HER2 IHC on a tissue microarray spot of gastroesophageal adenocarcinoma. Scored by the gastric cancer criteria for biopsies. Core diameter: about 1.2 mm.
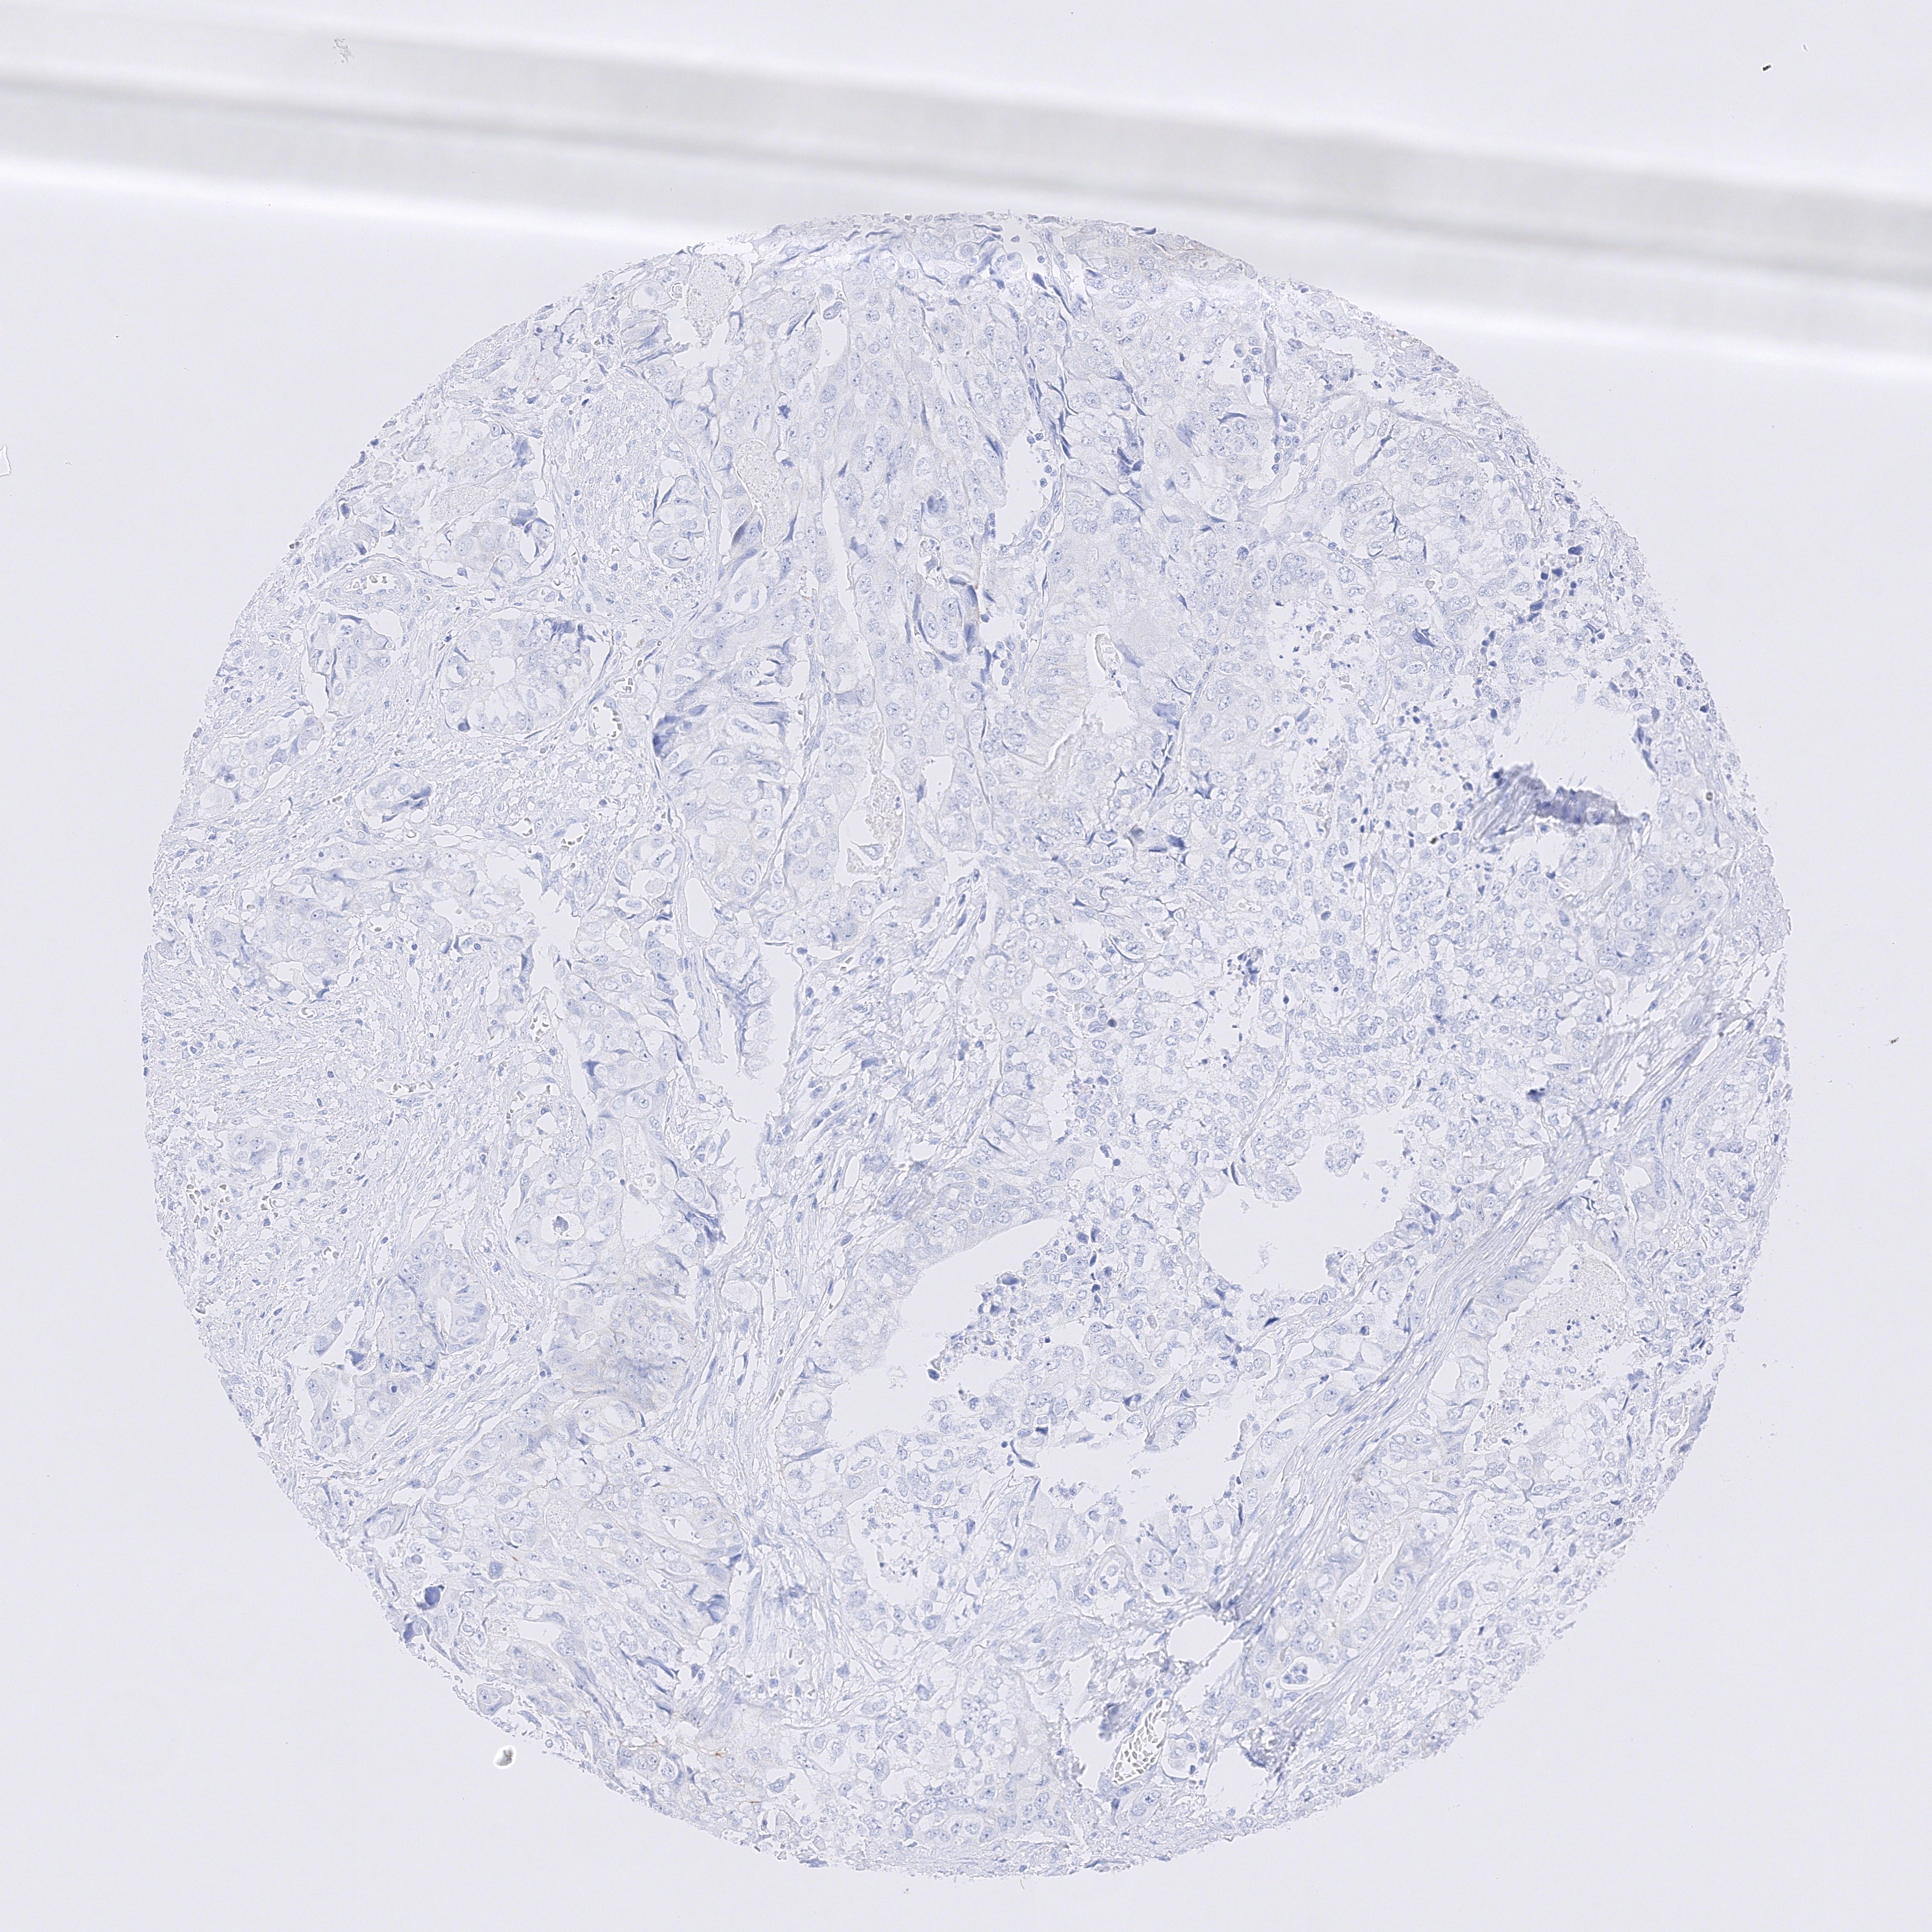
IHC score: 0 (negative).